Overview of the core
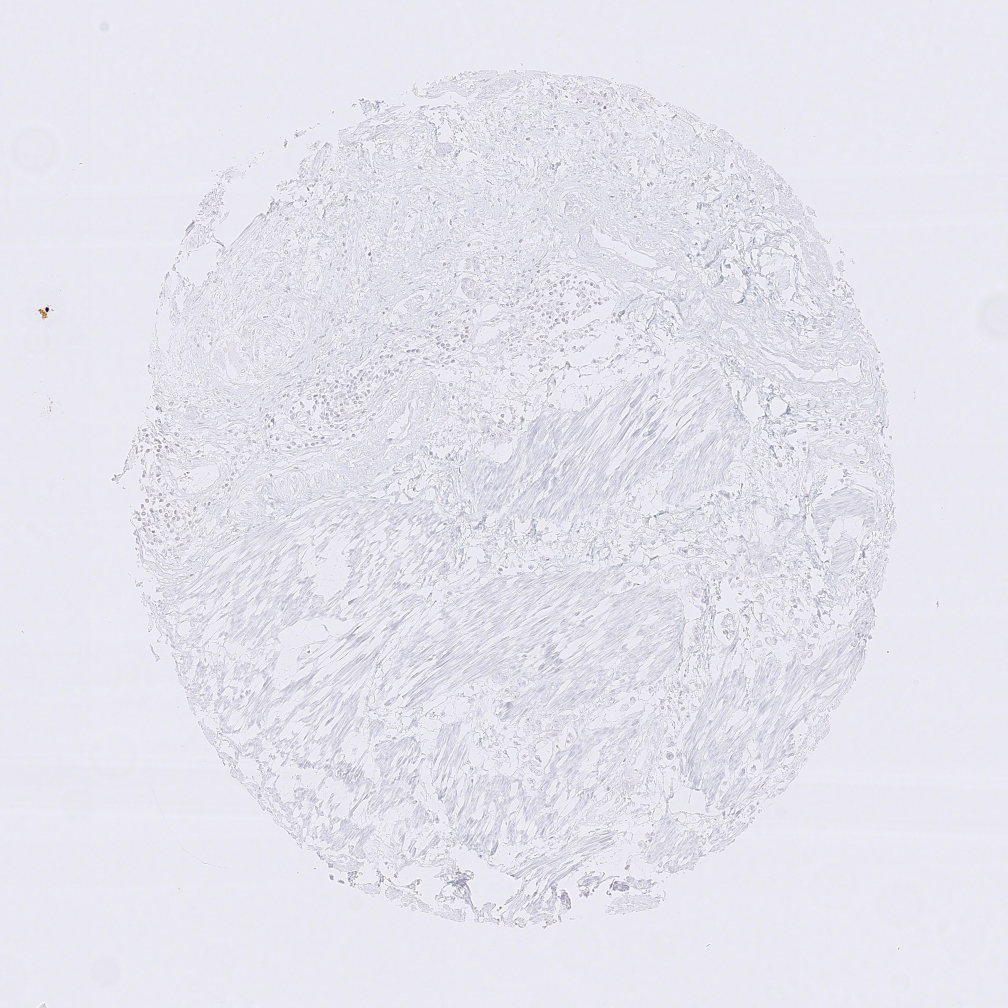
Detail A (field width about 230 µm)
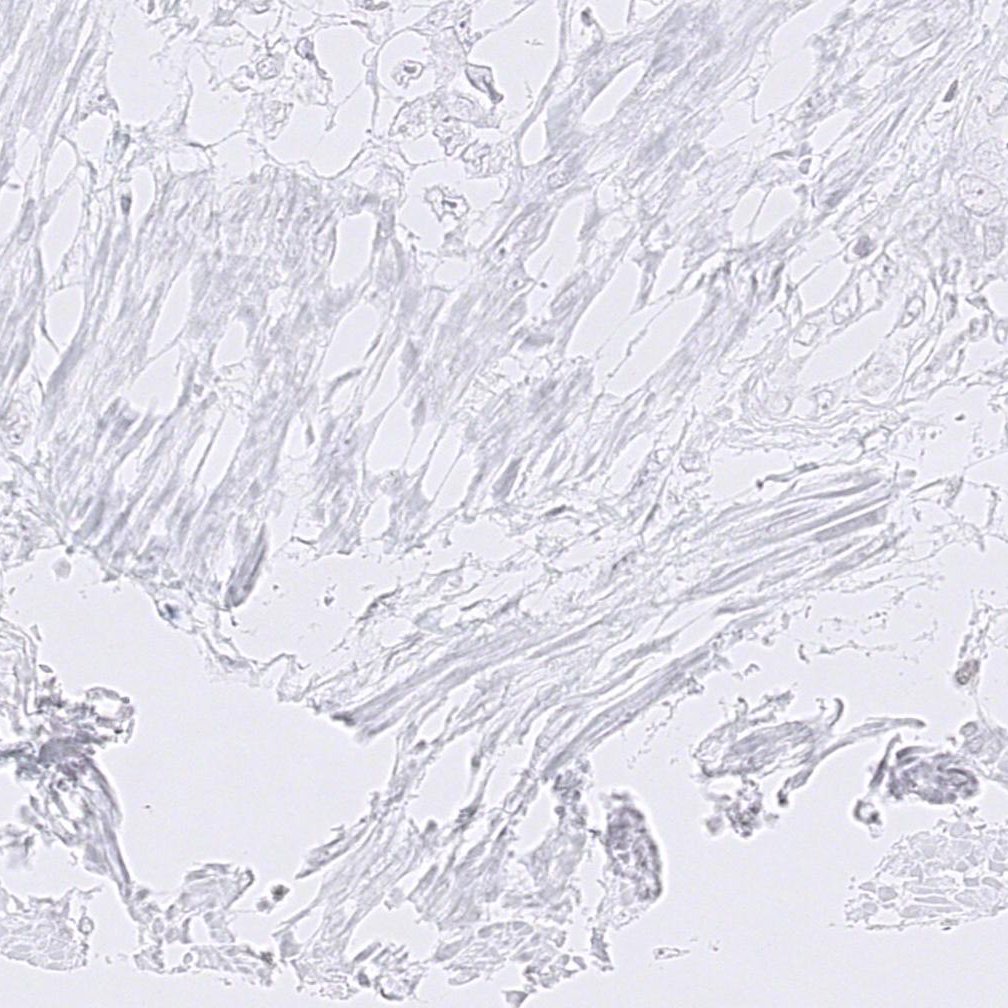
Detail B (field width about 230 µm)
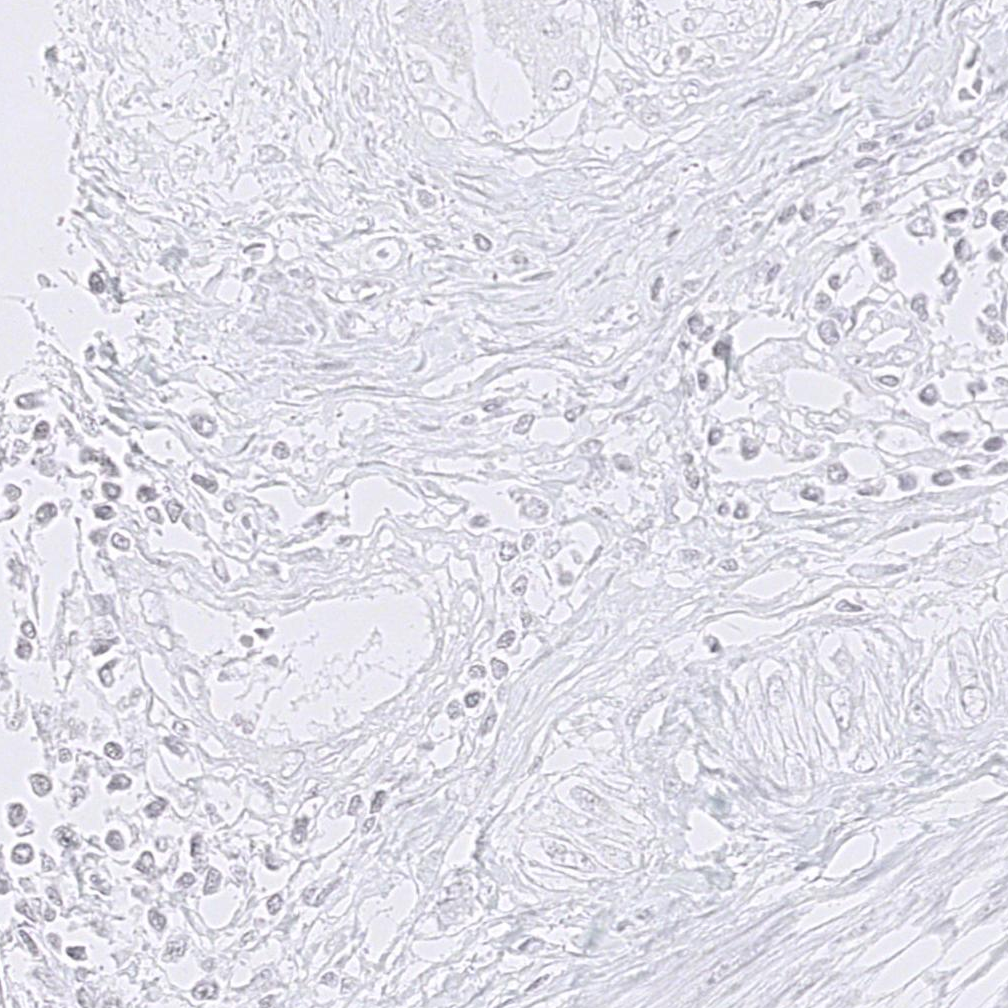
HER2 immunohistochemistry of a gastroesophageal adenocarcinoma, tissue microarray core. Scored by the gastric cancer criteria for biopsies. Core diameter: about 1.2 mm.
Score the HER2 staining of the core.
Negative for HER2 by immunohistochemistry (score 0).